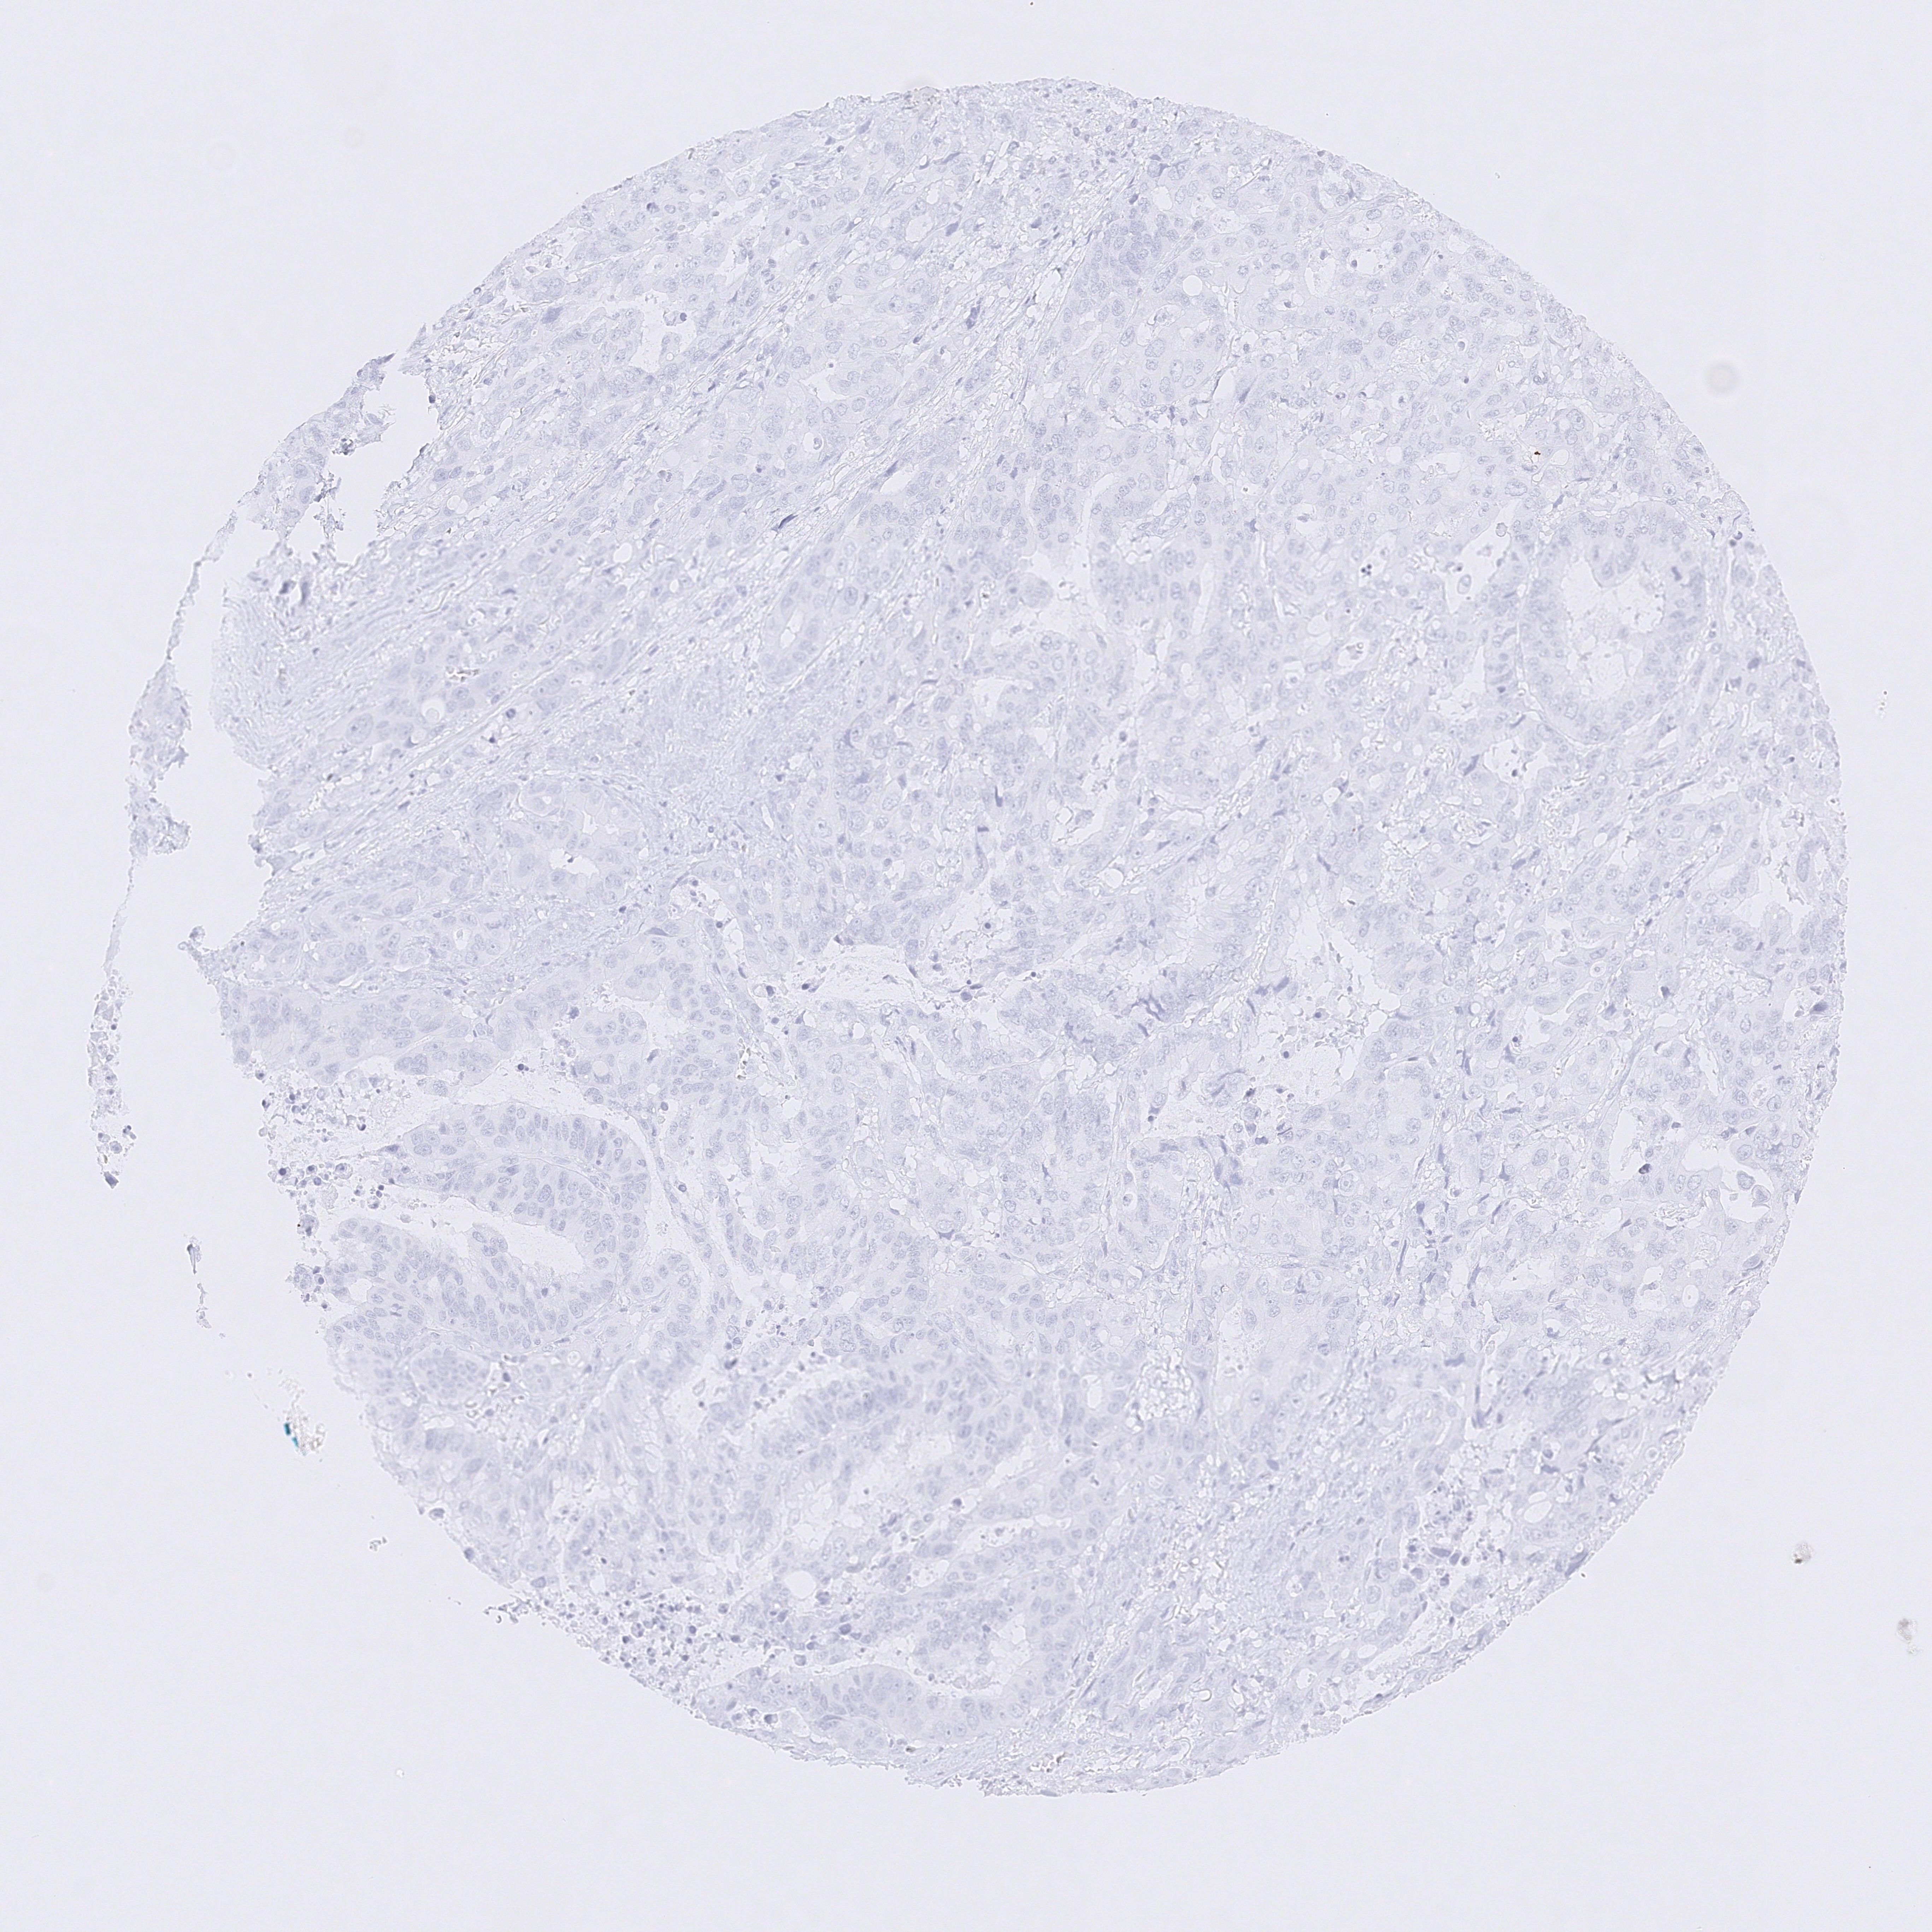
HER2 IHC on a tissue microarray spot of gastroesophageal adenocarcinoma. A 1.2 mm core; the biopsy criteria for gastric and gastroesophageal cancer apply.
HER2 score: 0
Interpretation: negative